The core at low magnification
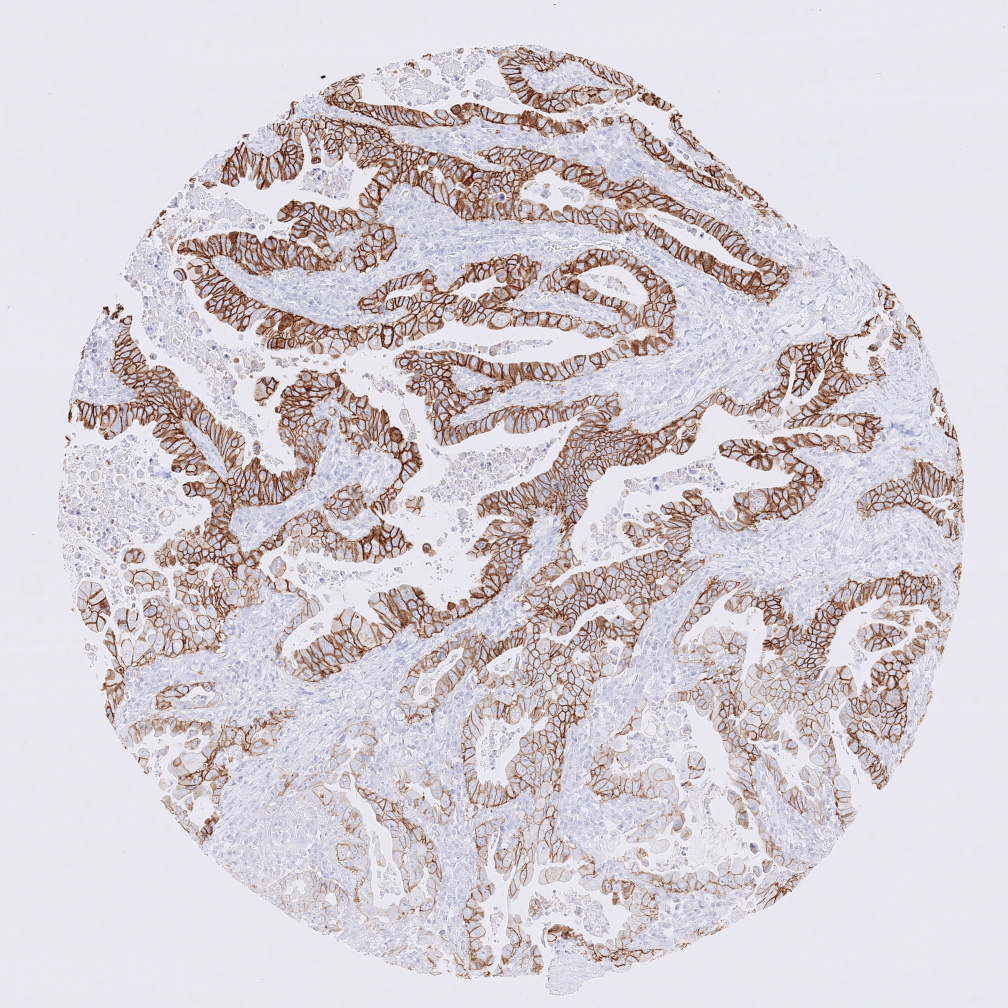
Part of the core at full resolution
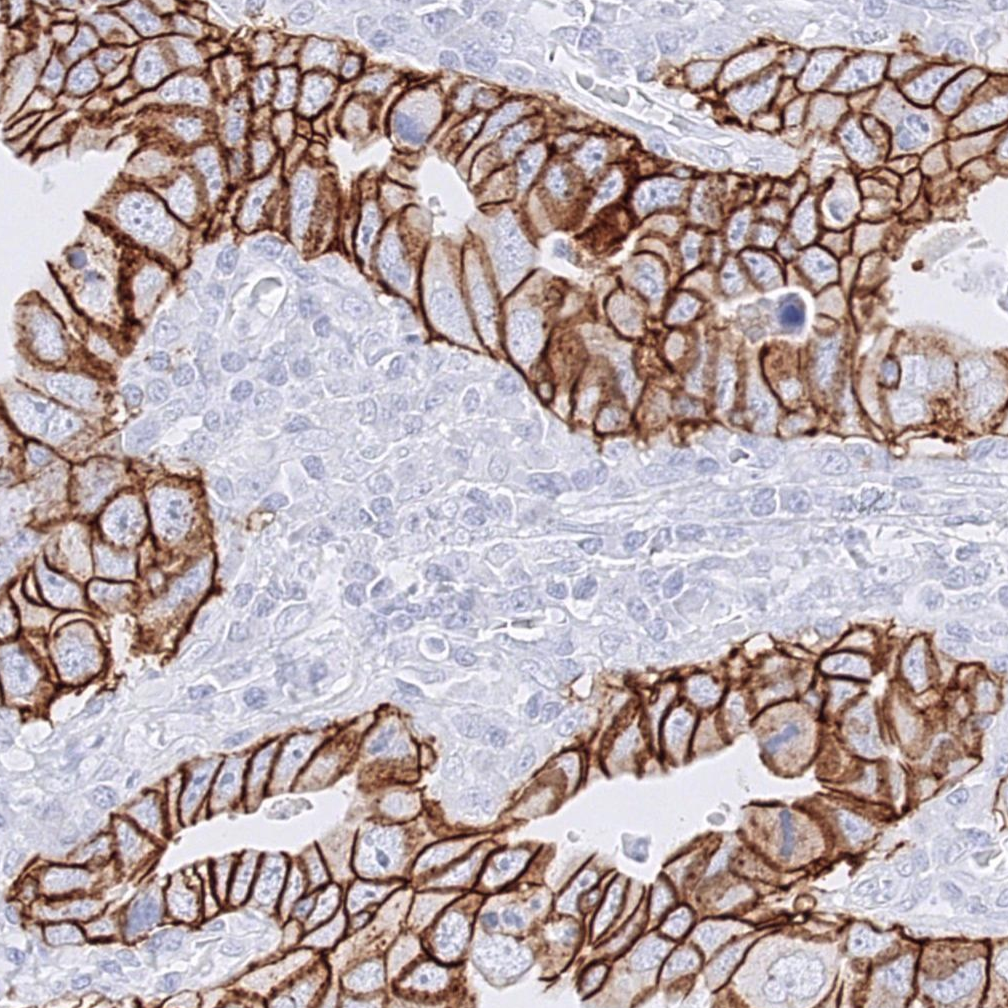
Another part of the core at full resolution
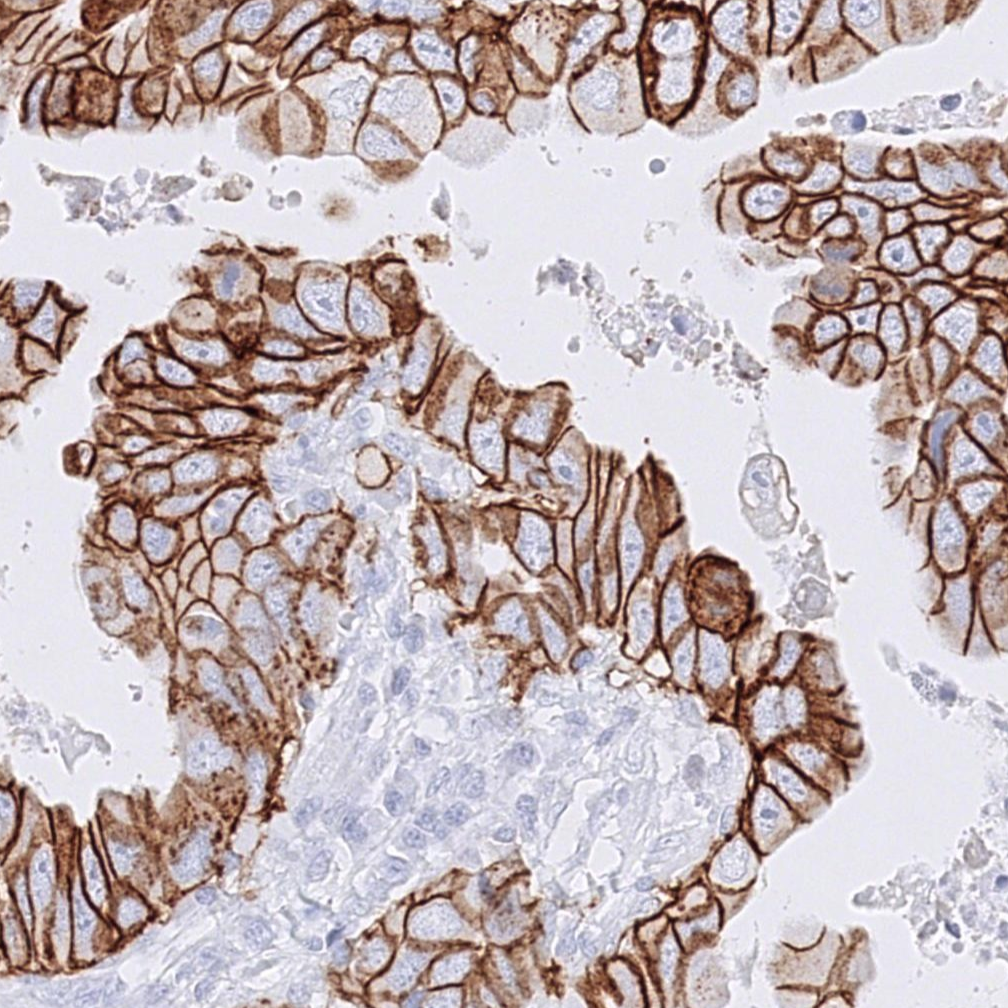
Gastroesophageal adenocarcinoma stained for HER2.
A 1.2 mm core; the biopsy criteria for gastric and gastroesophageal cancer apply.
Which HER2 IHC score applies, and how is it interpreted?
HER2 IHC score 3+, positive.